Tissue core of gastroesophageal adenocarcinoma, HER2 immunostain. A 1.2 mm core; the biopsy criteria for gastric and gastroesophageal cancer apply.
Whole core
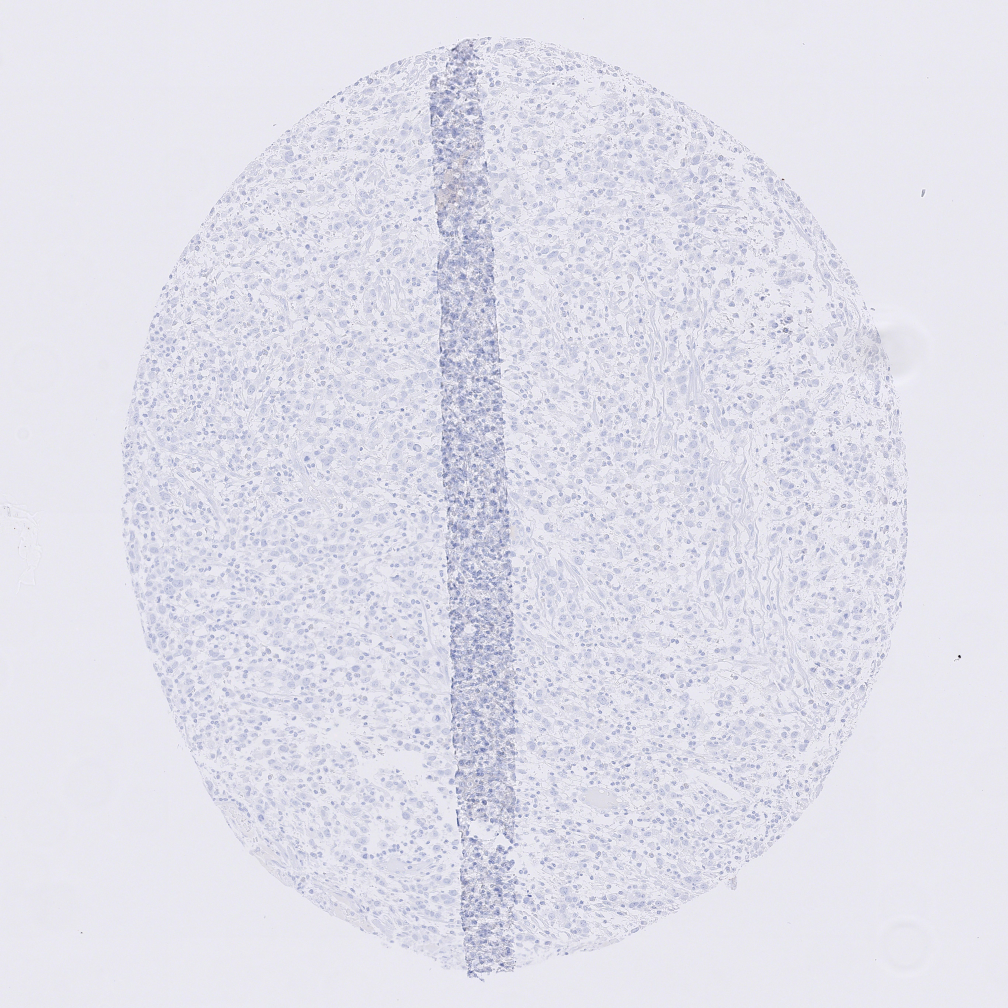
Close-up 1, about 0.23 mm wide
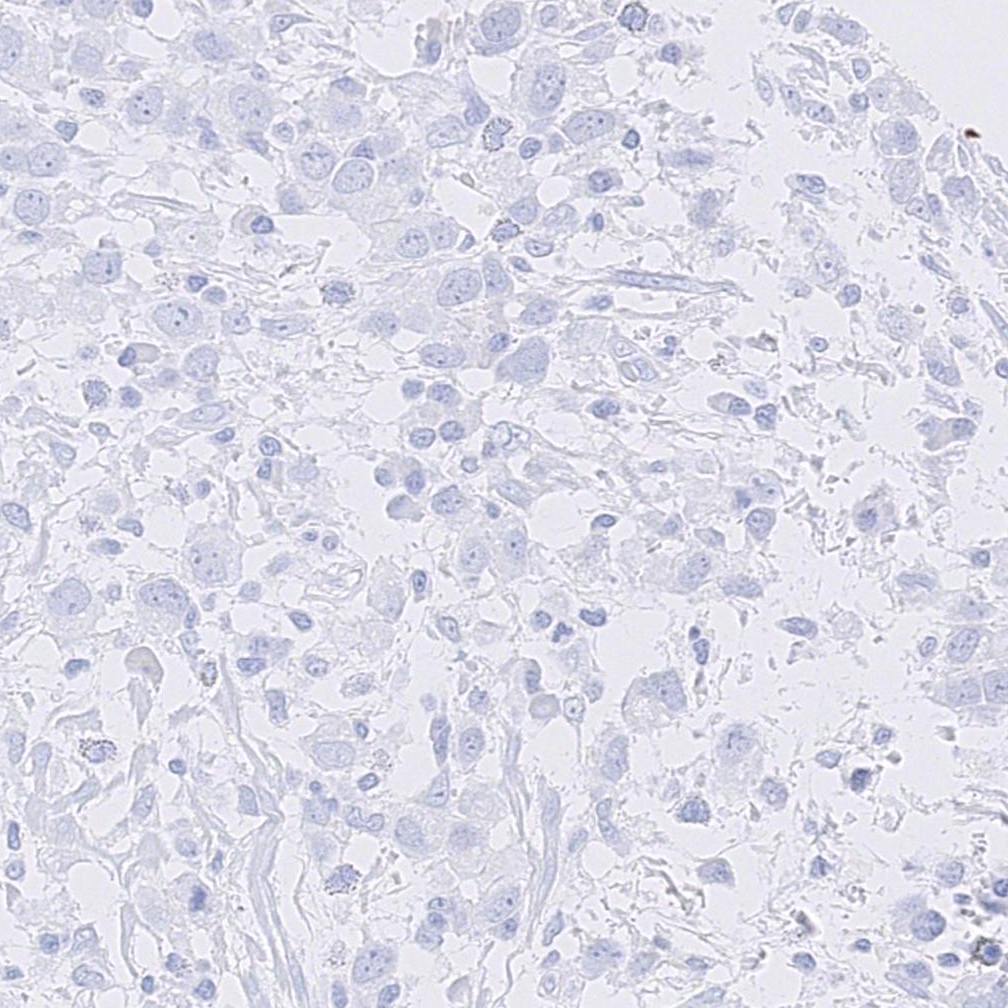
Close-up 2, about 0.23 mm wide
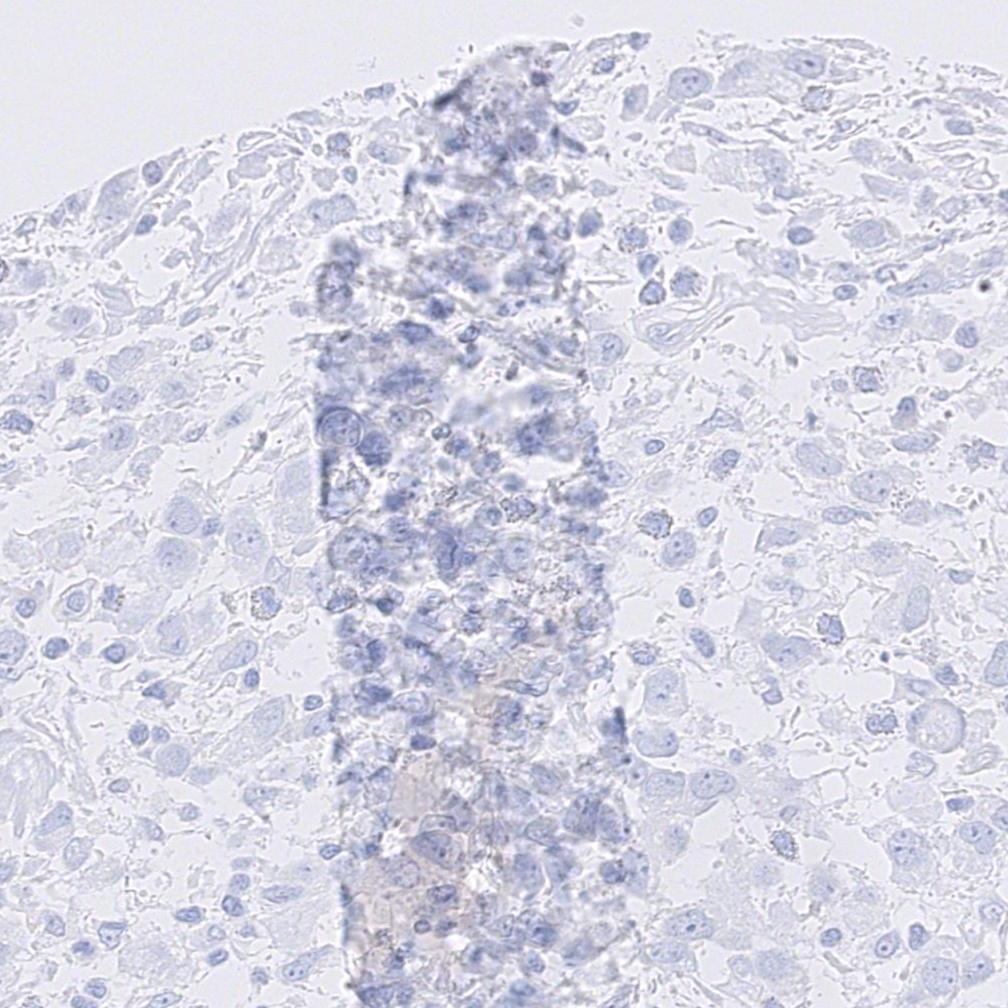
HER2 IHC score: 0
Interpretation: negative